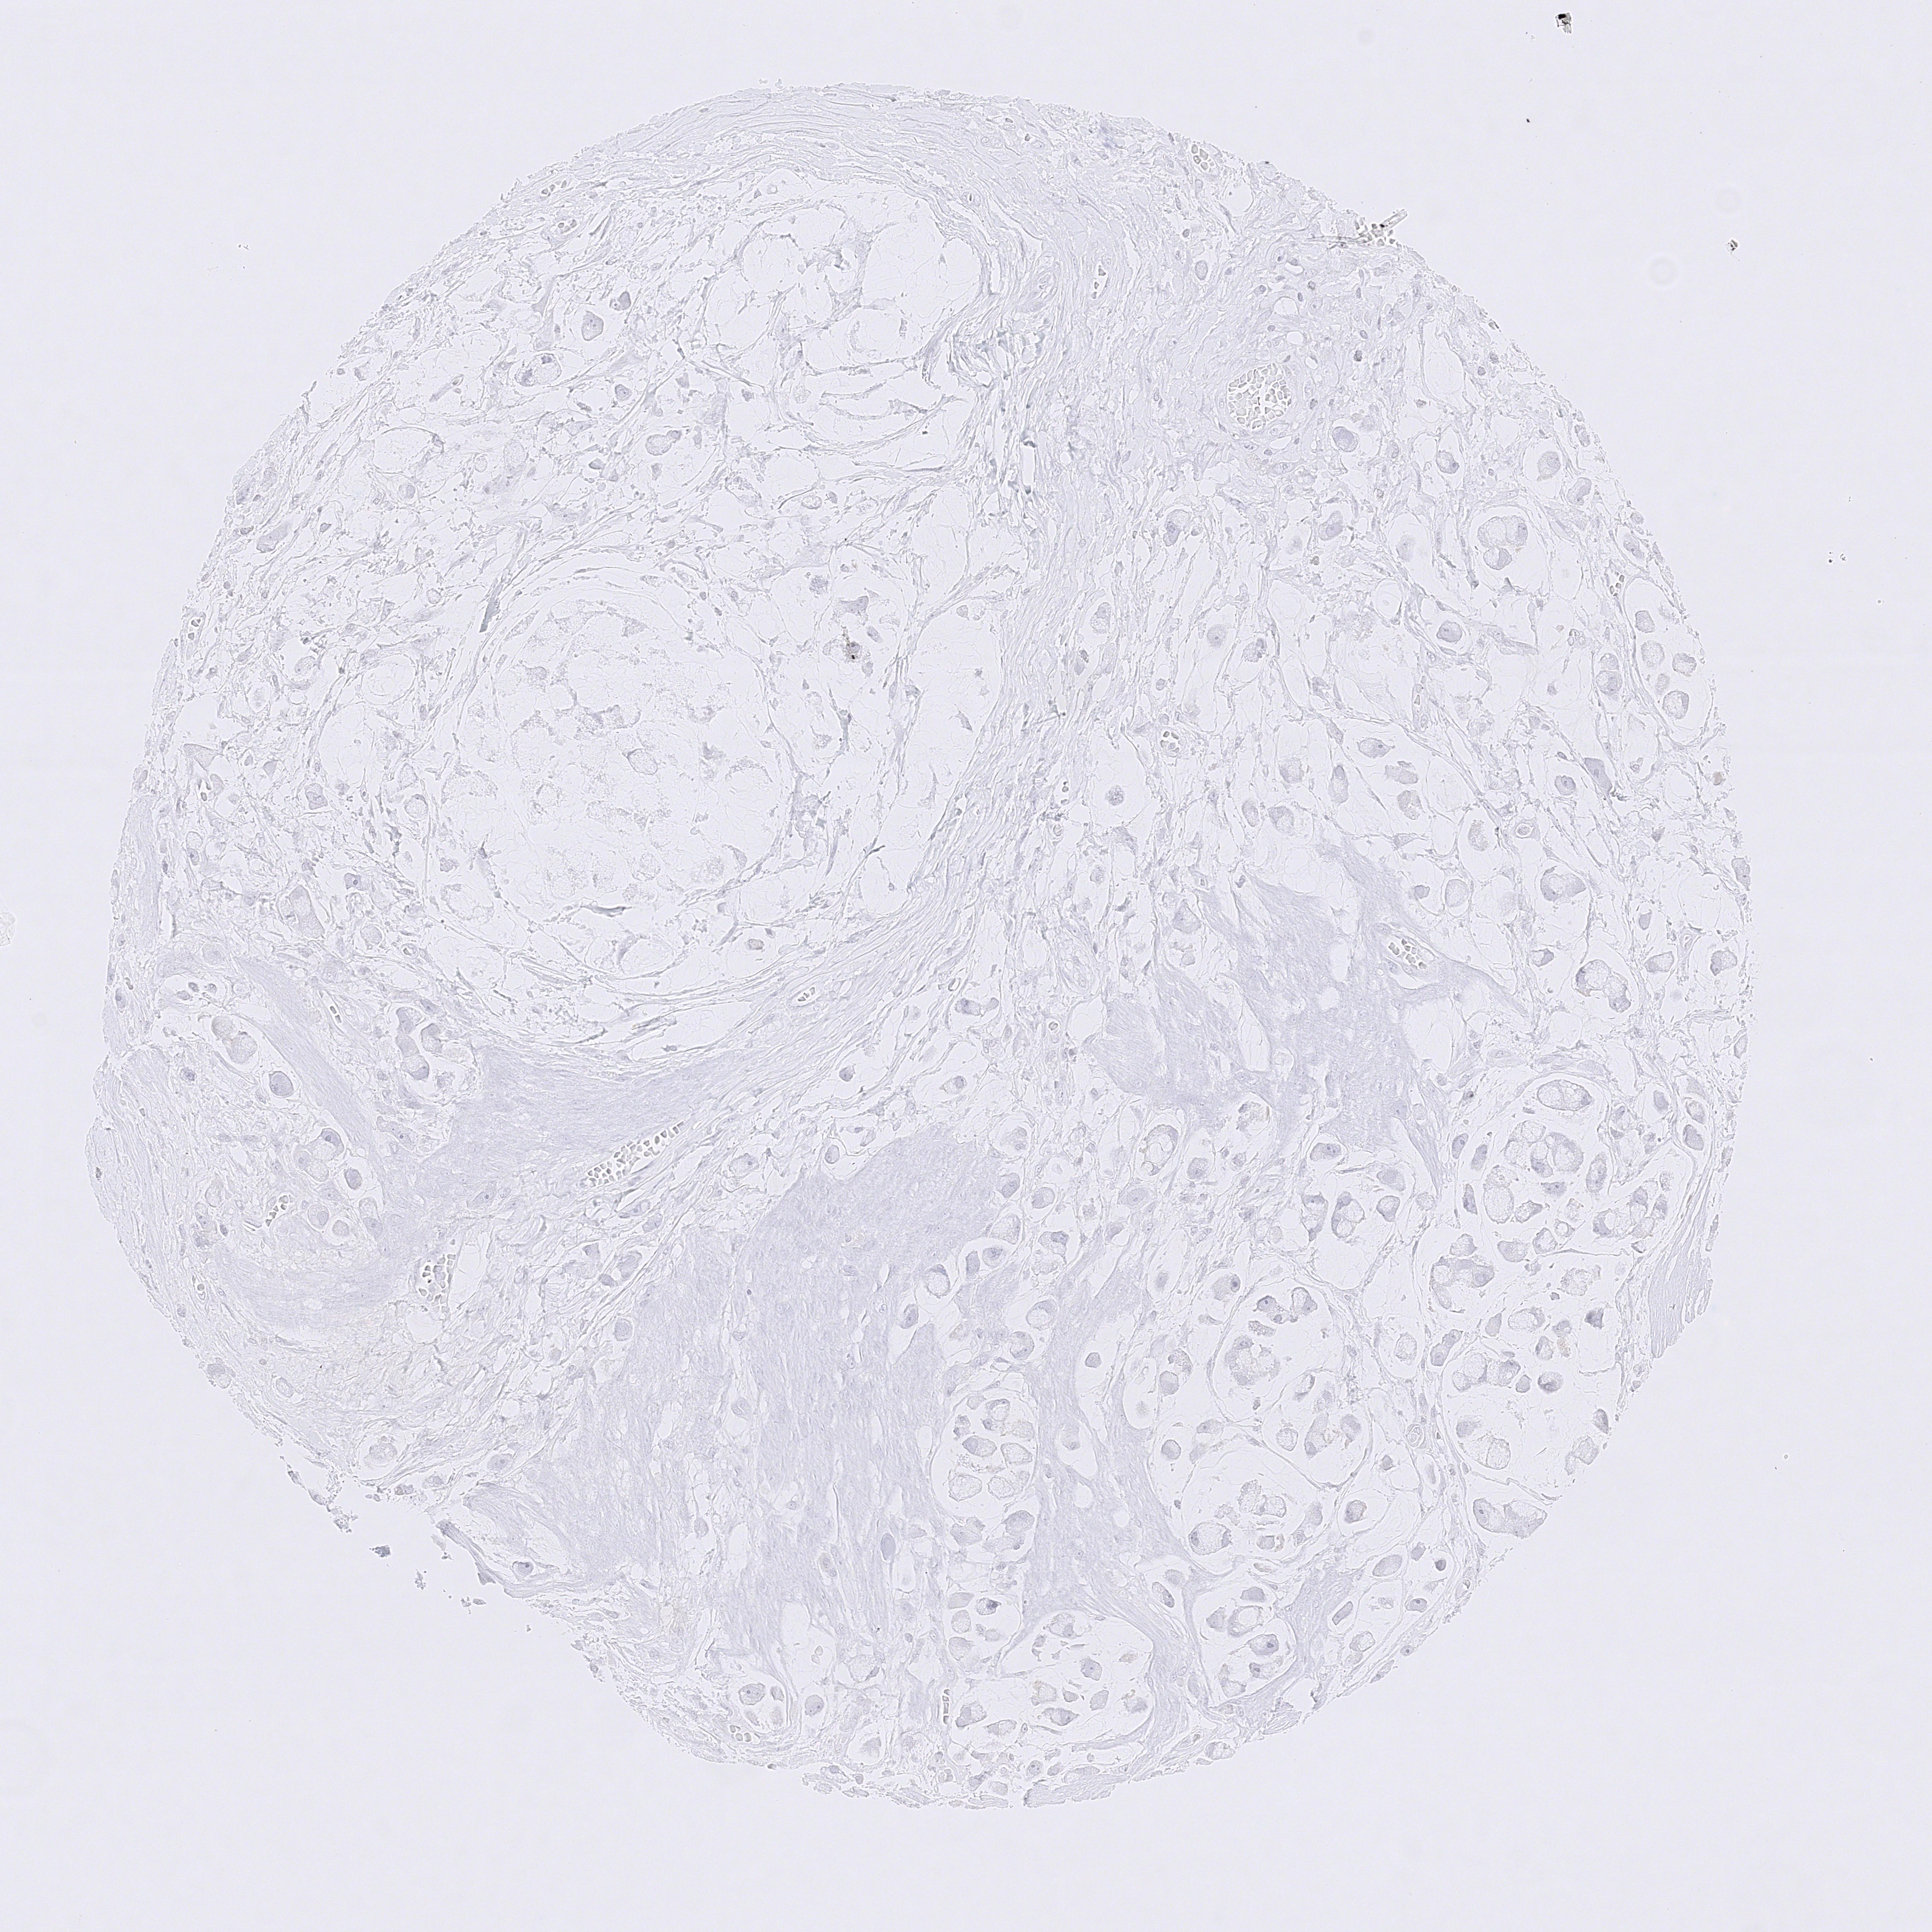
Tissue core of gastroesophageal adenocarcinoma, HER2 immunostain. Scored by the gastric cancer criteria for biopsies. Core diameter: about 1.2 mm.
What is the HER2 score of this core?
HER2 score: 0 (negative).